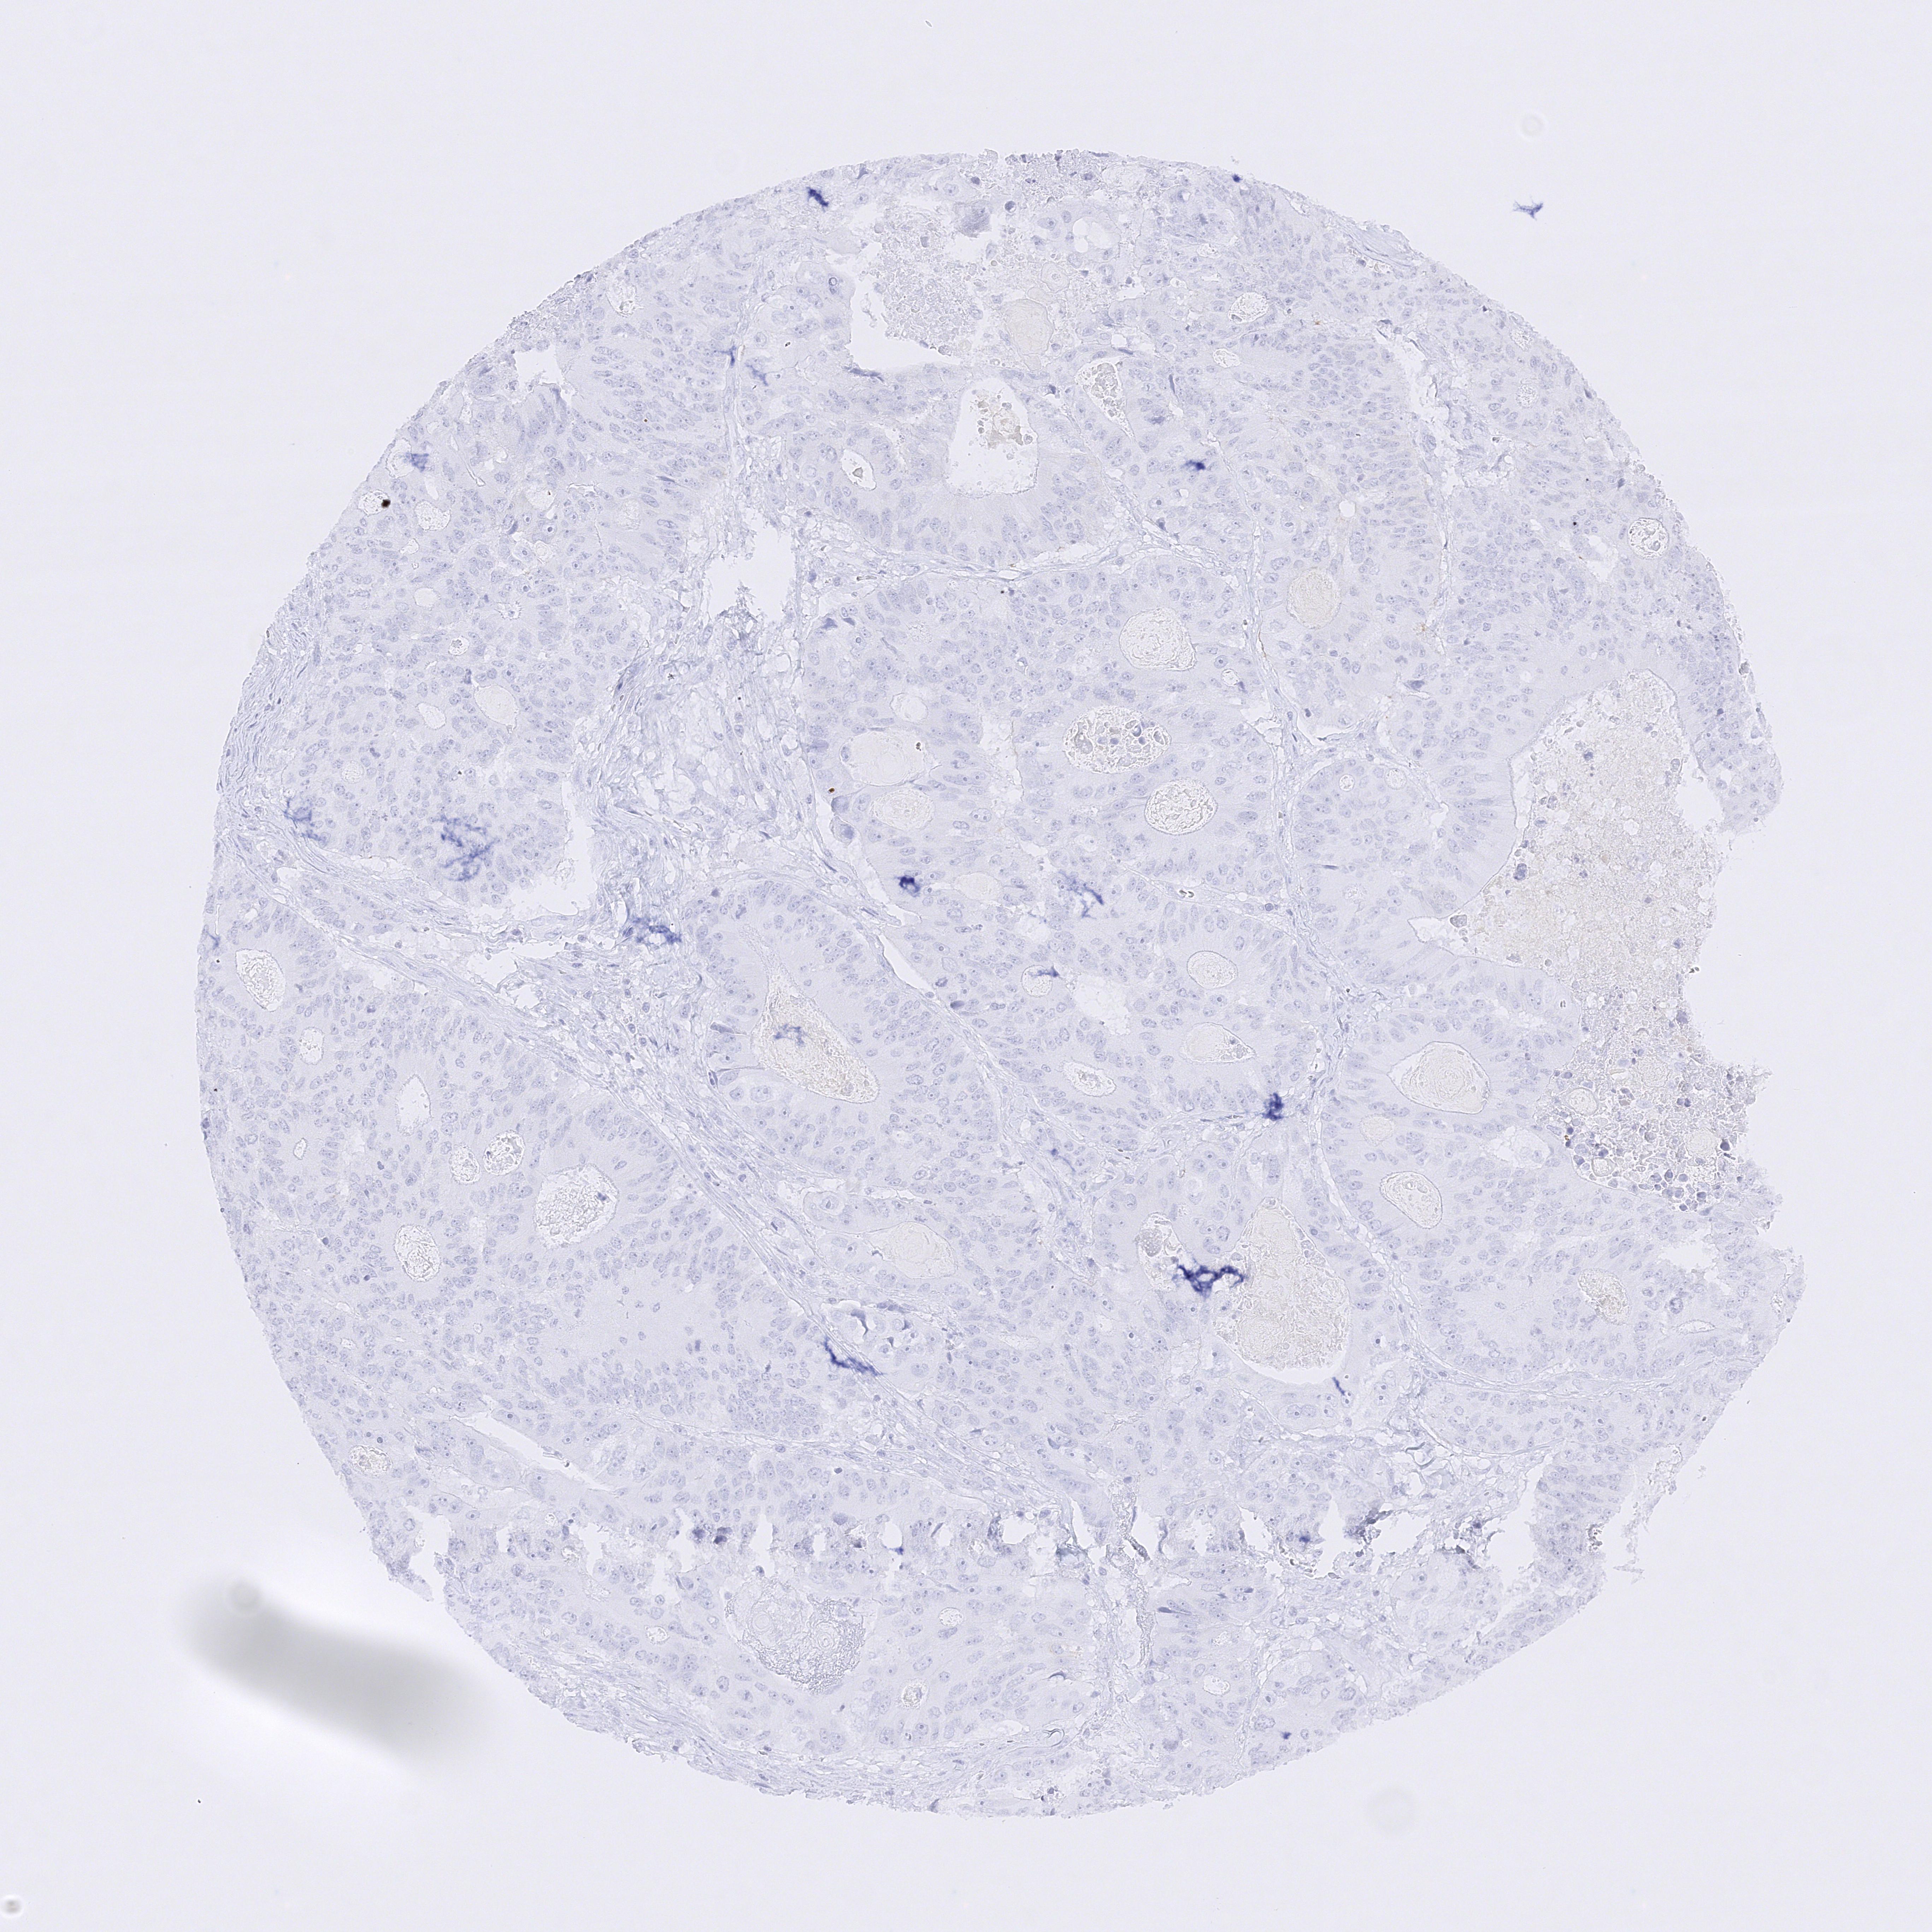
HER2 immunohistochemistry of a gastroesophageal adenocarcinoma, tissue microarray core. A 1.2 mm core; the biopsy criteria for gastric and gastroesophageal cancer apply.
HER2 score: 0
Interpretation: negative